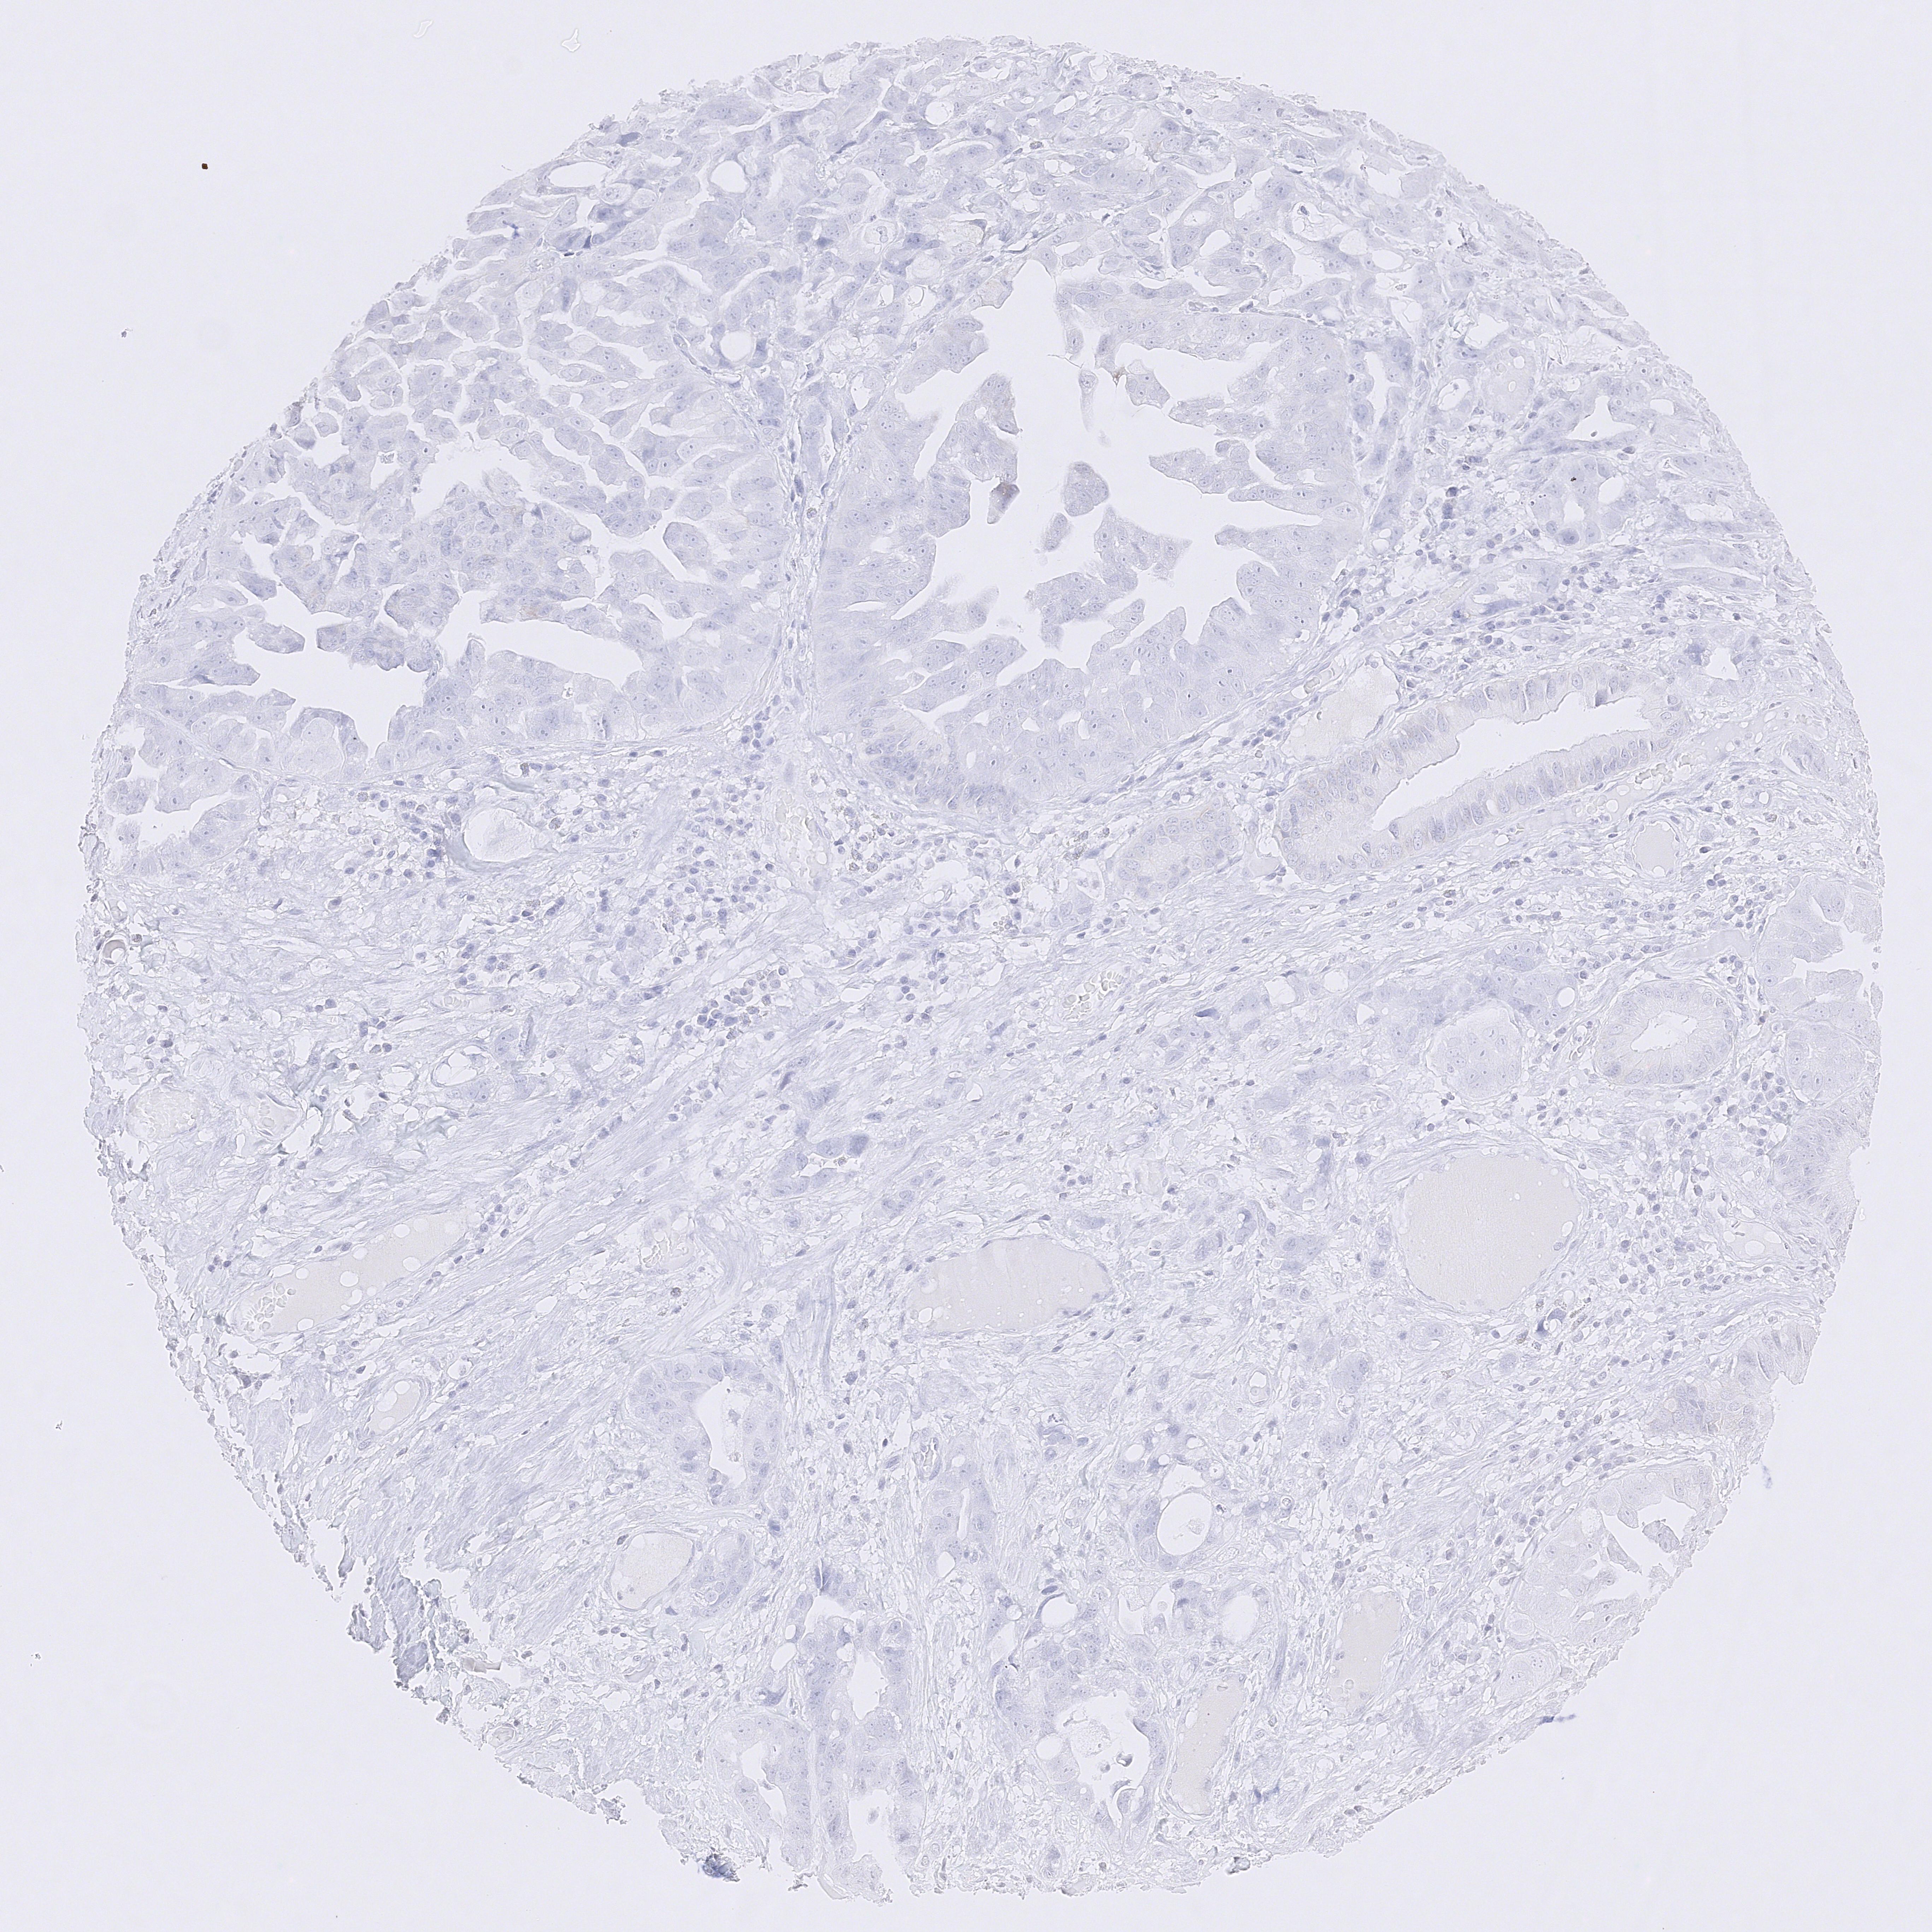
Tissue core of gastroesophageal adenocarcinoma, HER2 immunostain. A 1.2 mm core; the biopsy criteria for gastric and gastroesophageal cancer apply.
Score 0, which is negative.